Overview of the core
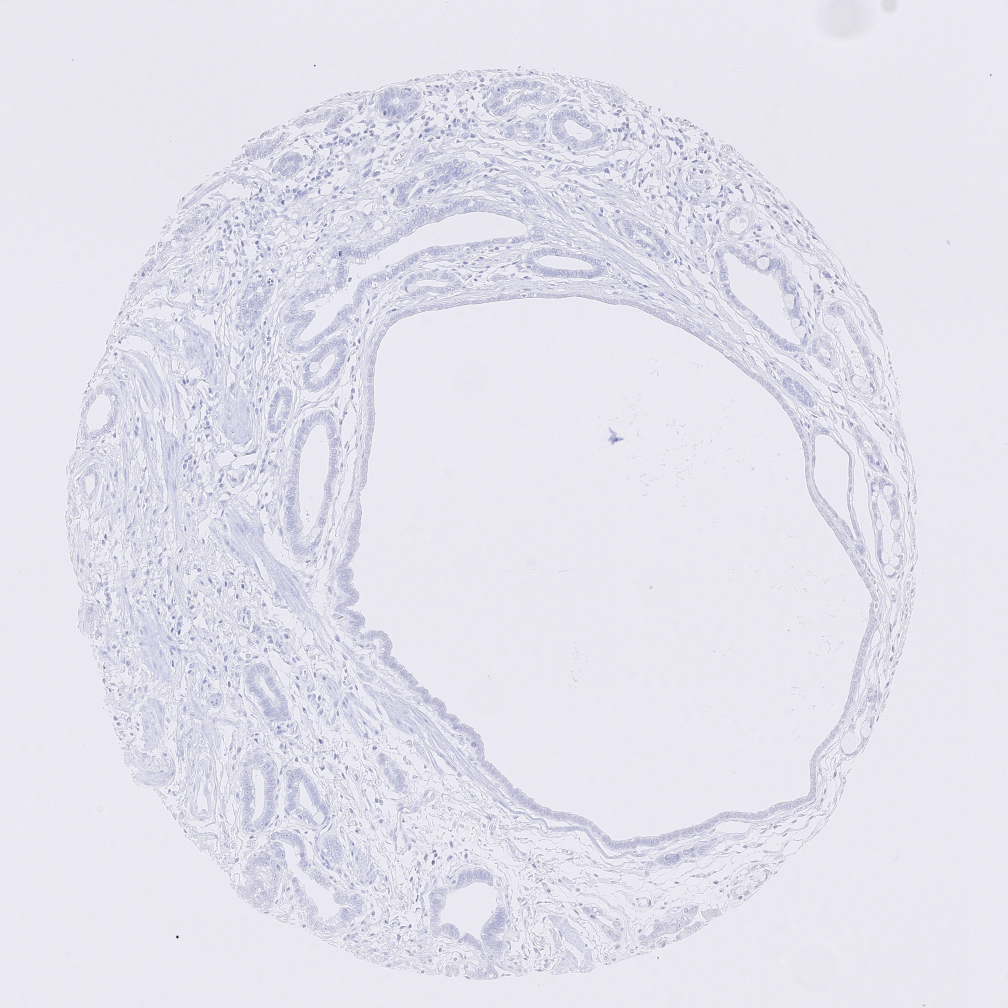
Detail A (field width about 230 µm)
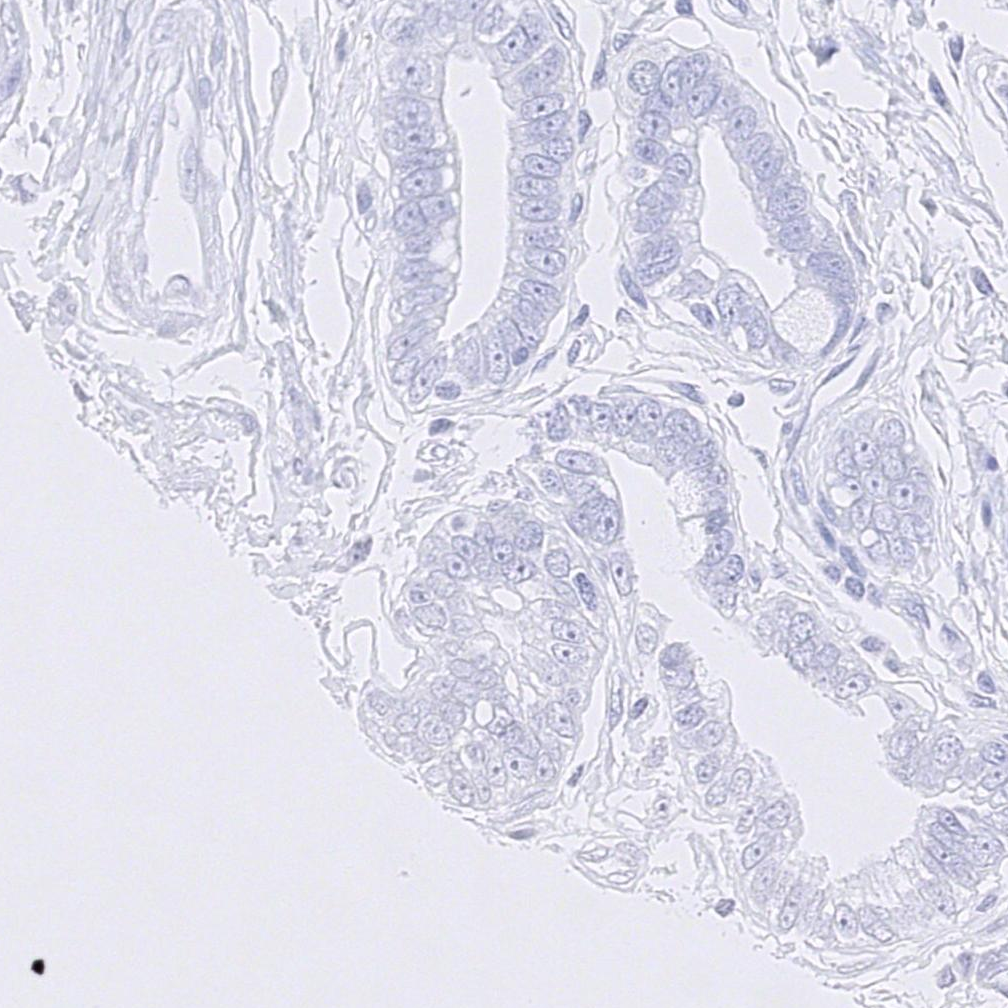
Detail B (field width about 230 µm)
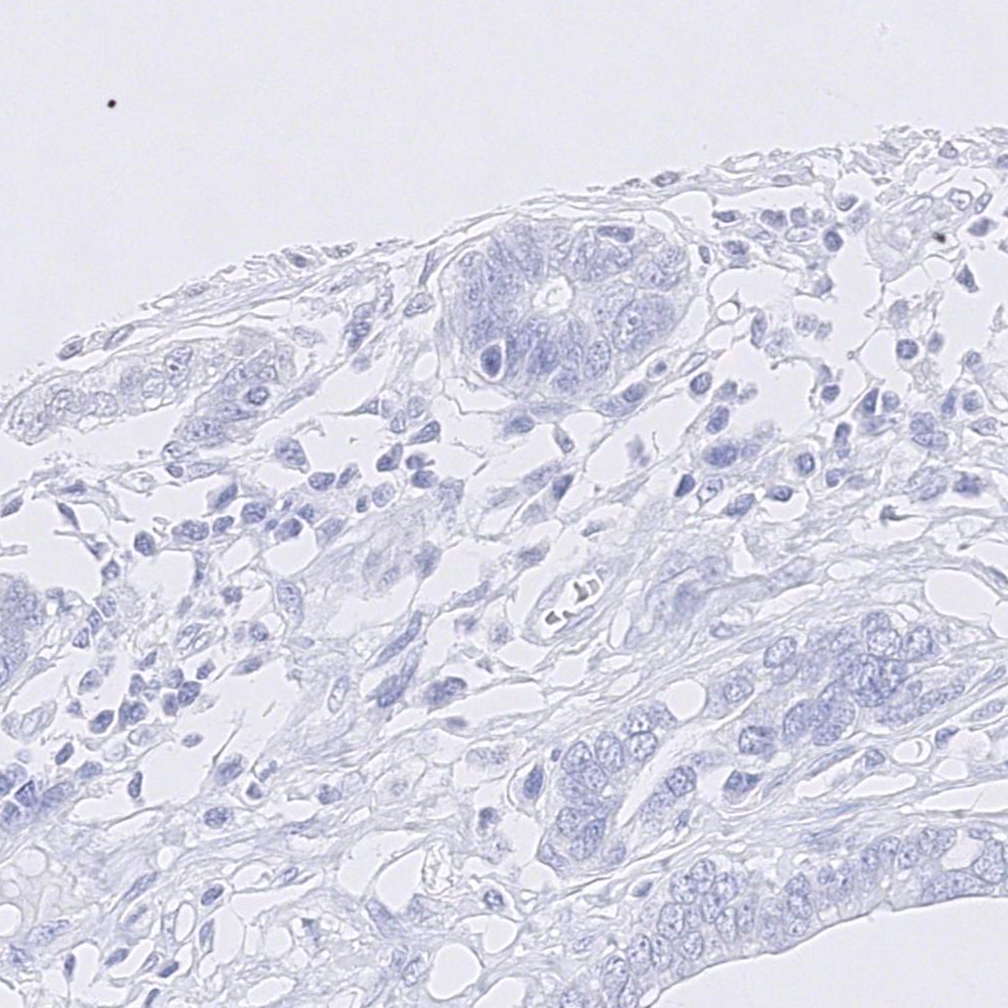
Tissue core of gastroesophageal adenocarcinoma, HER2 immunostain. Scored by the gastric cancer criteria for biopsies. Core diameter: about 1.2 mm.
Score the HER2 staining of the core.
IHC score: 0, negative. This score means no membrane staining, or staining in fewer than 5 tumor cells.